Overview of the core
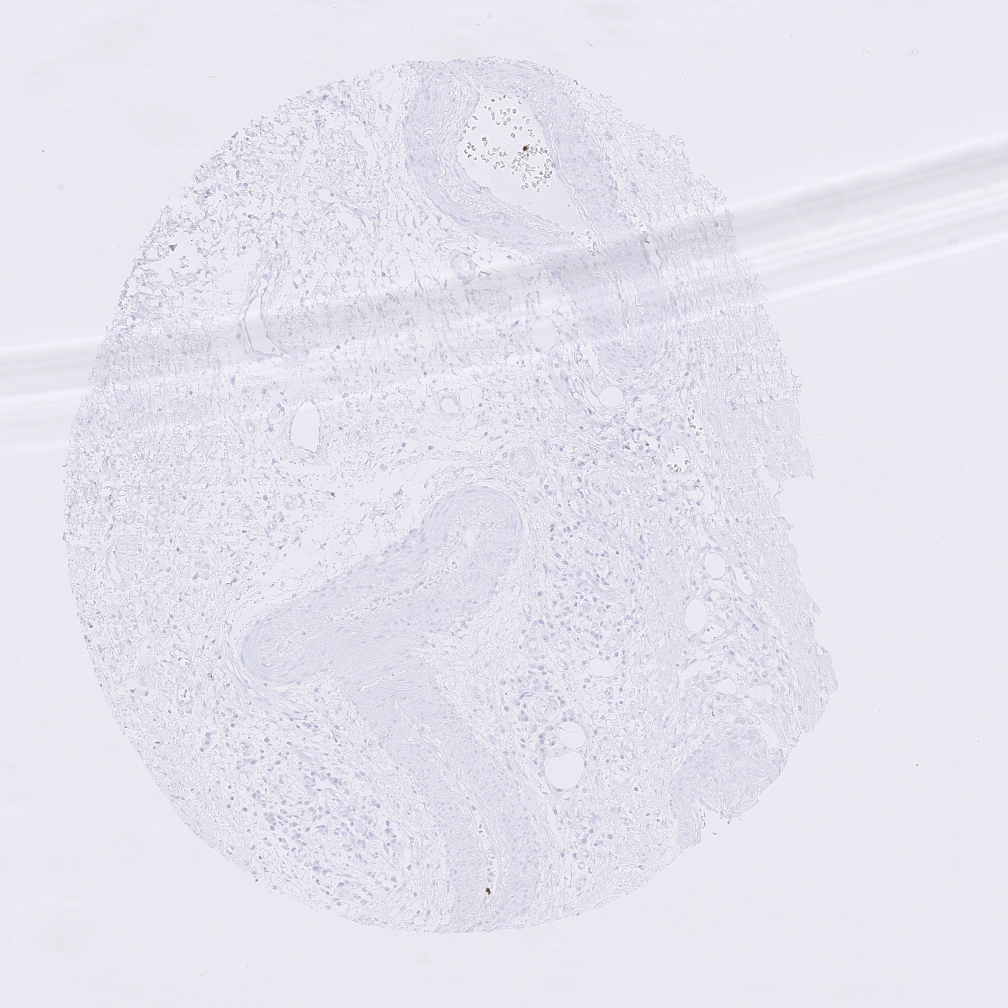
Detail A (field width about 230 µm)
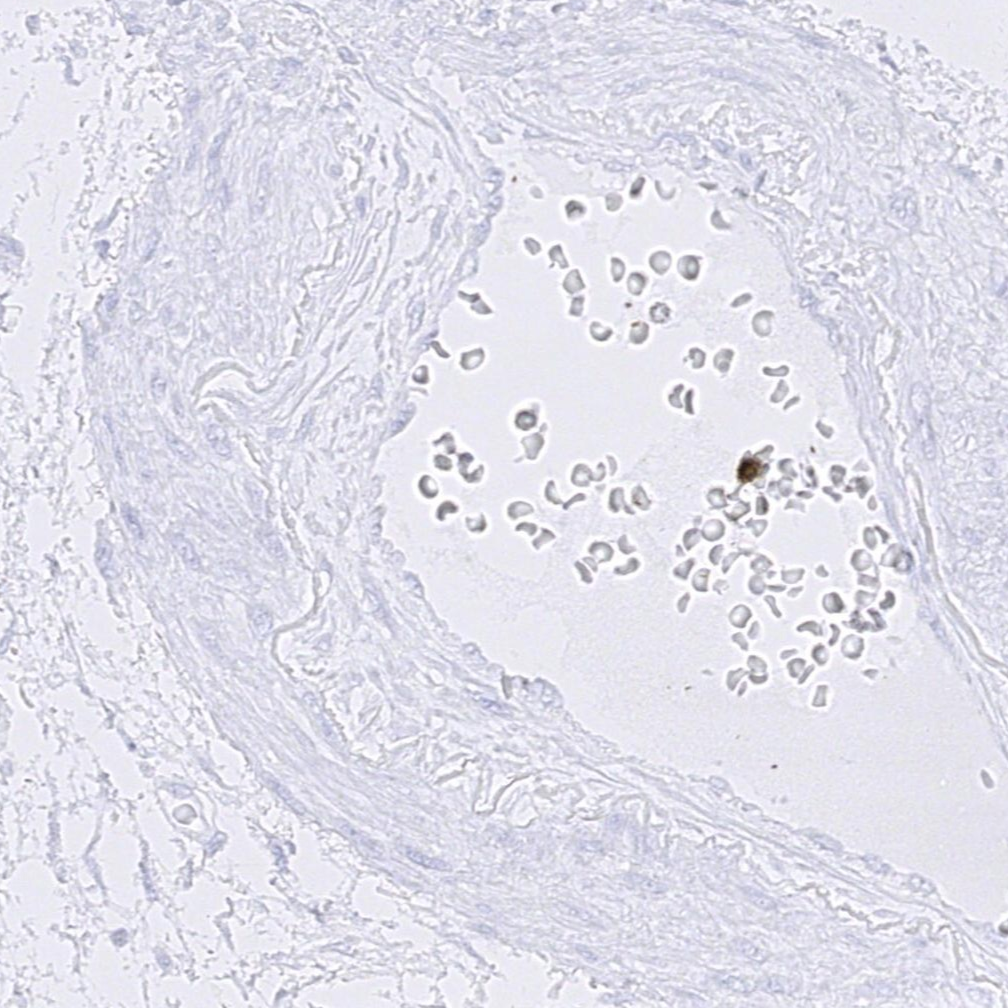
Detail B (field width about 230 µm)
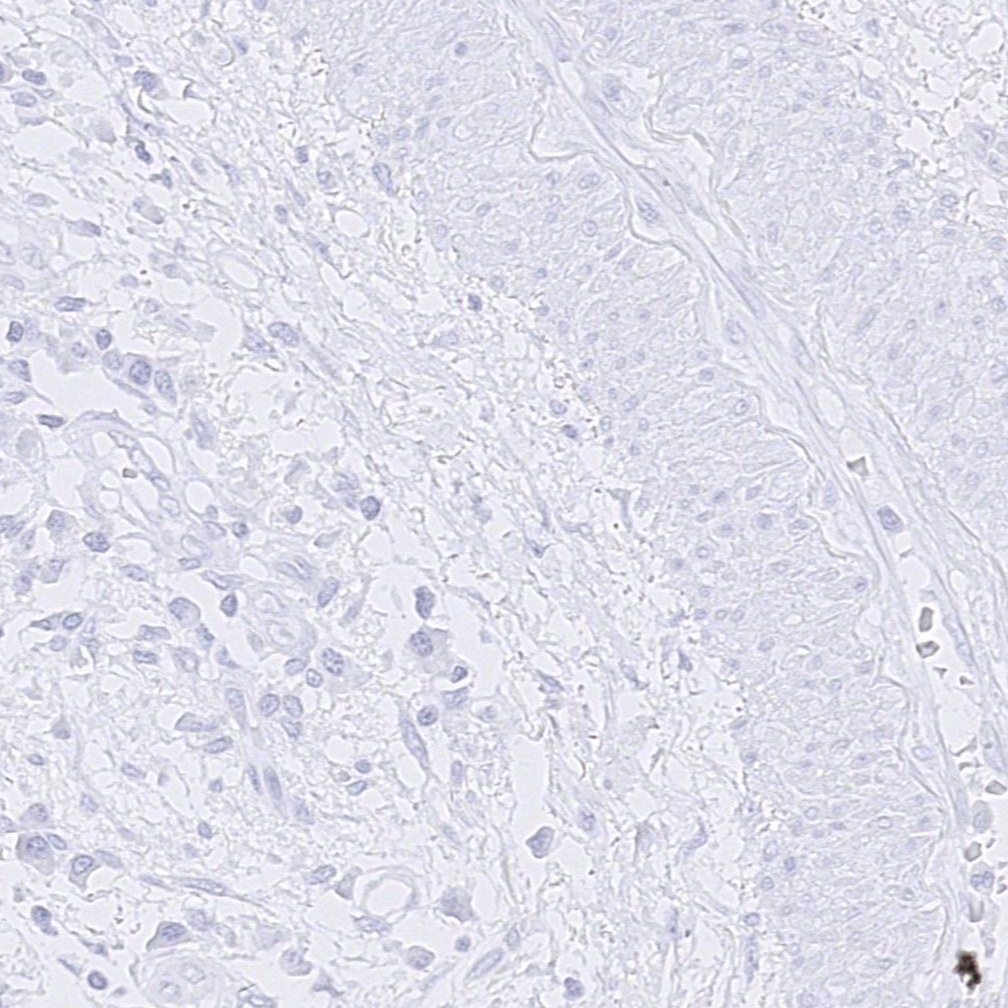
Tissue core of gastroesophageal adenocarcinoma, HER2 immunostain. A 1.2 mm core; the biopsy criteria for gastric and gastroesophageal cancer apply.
Score 0, which is negative.